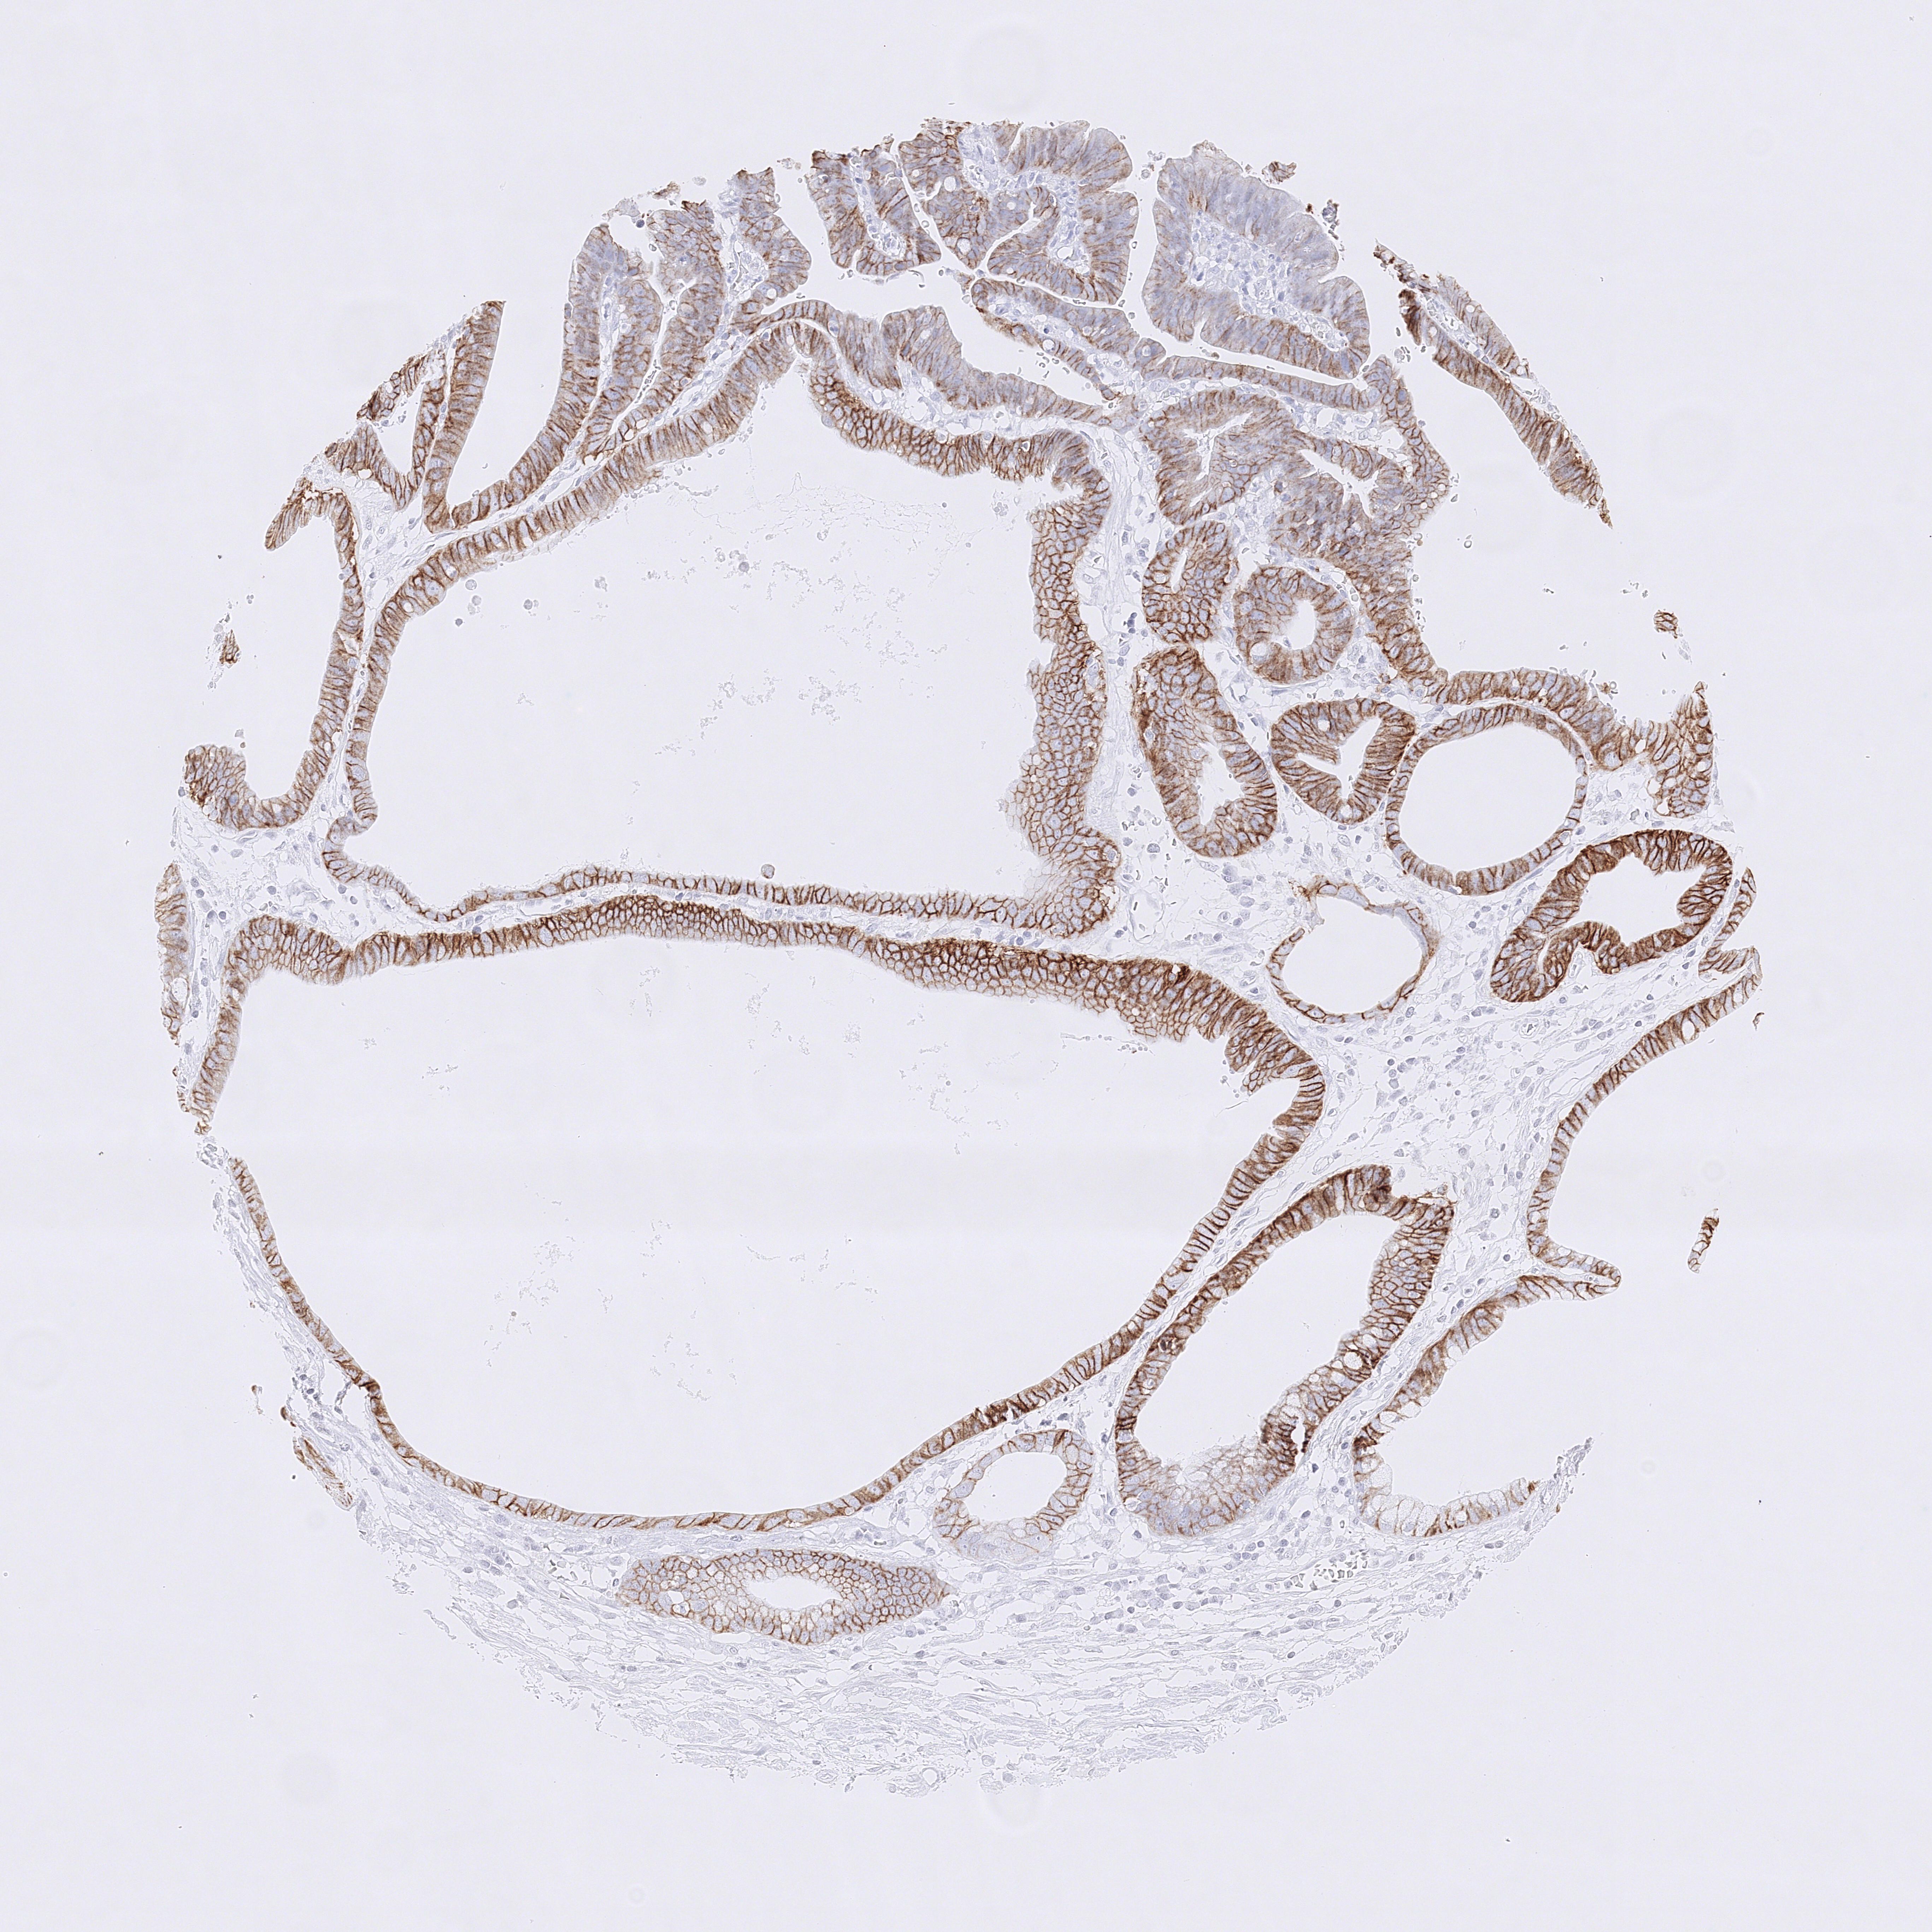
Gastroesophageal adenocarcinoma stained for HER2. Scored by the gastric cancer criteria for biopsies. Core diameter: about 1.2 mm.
Positive for HER2 by immunohistochemistry (score 3+).